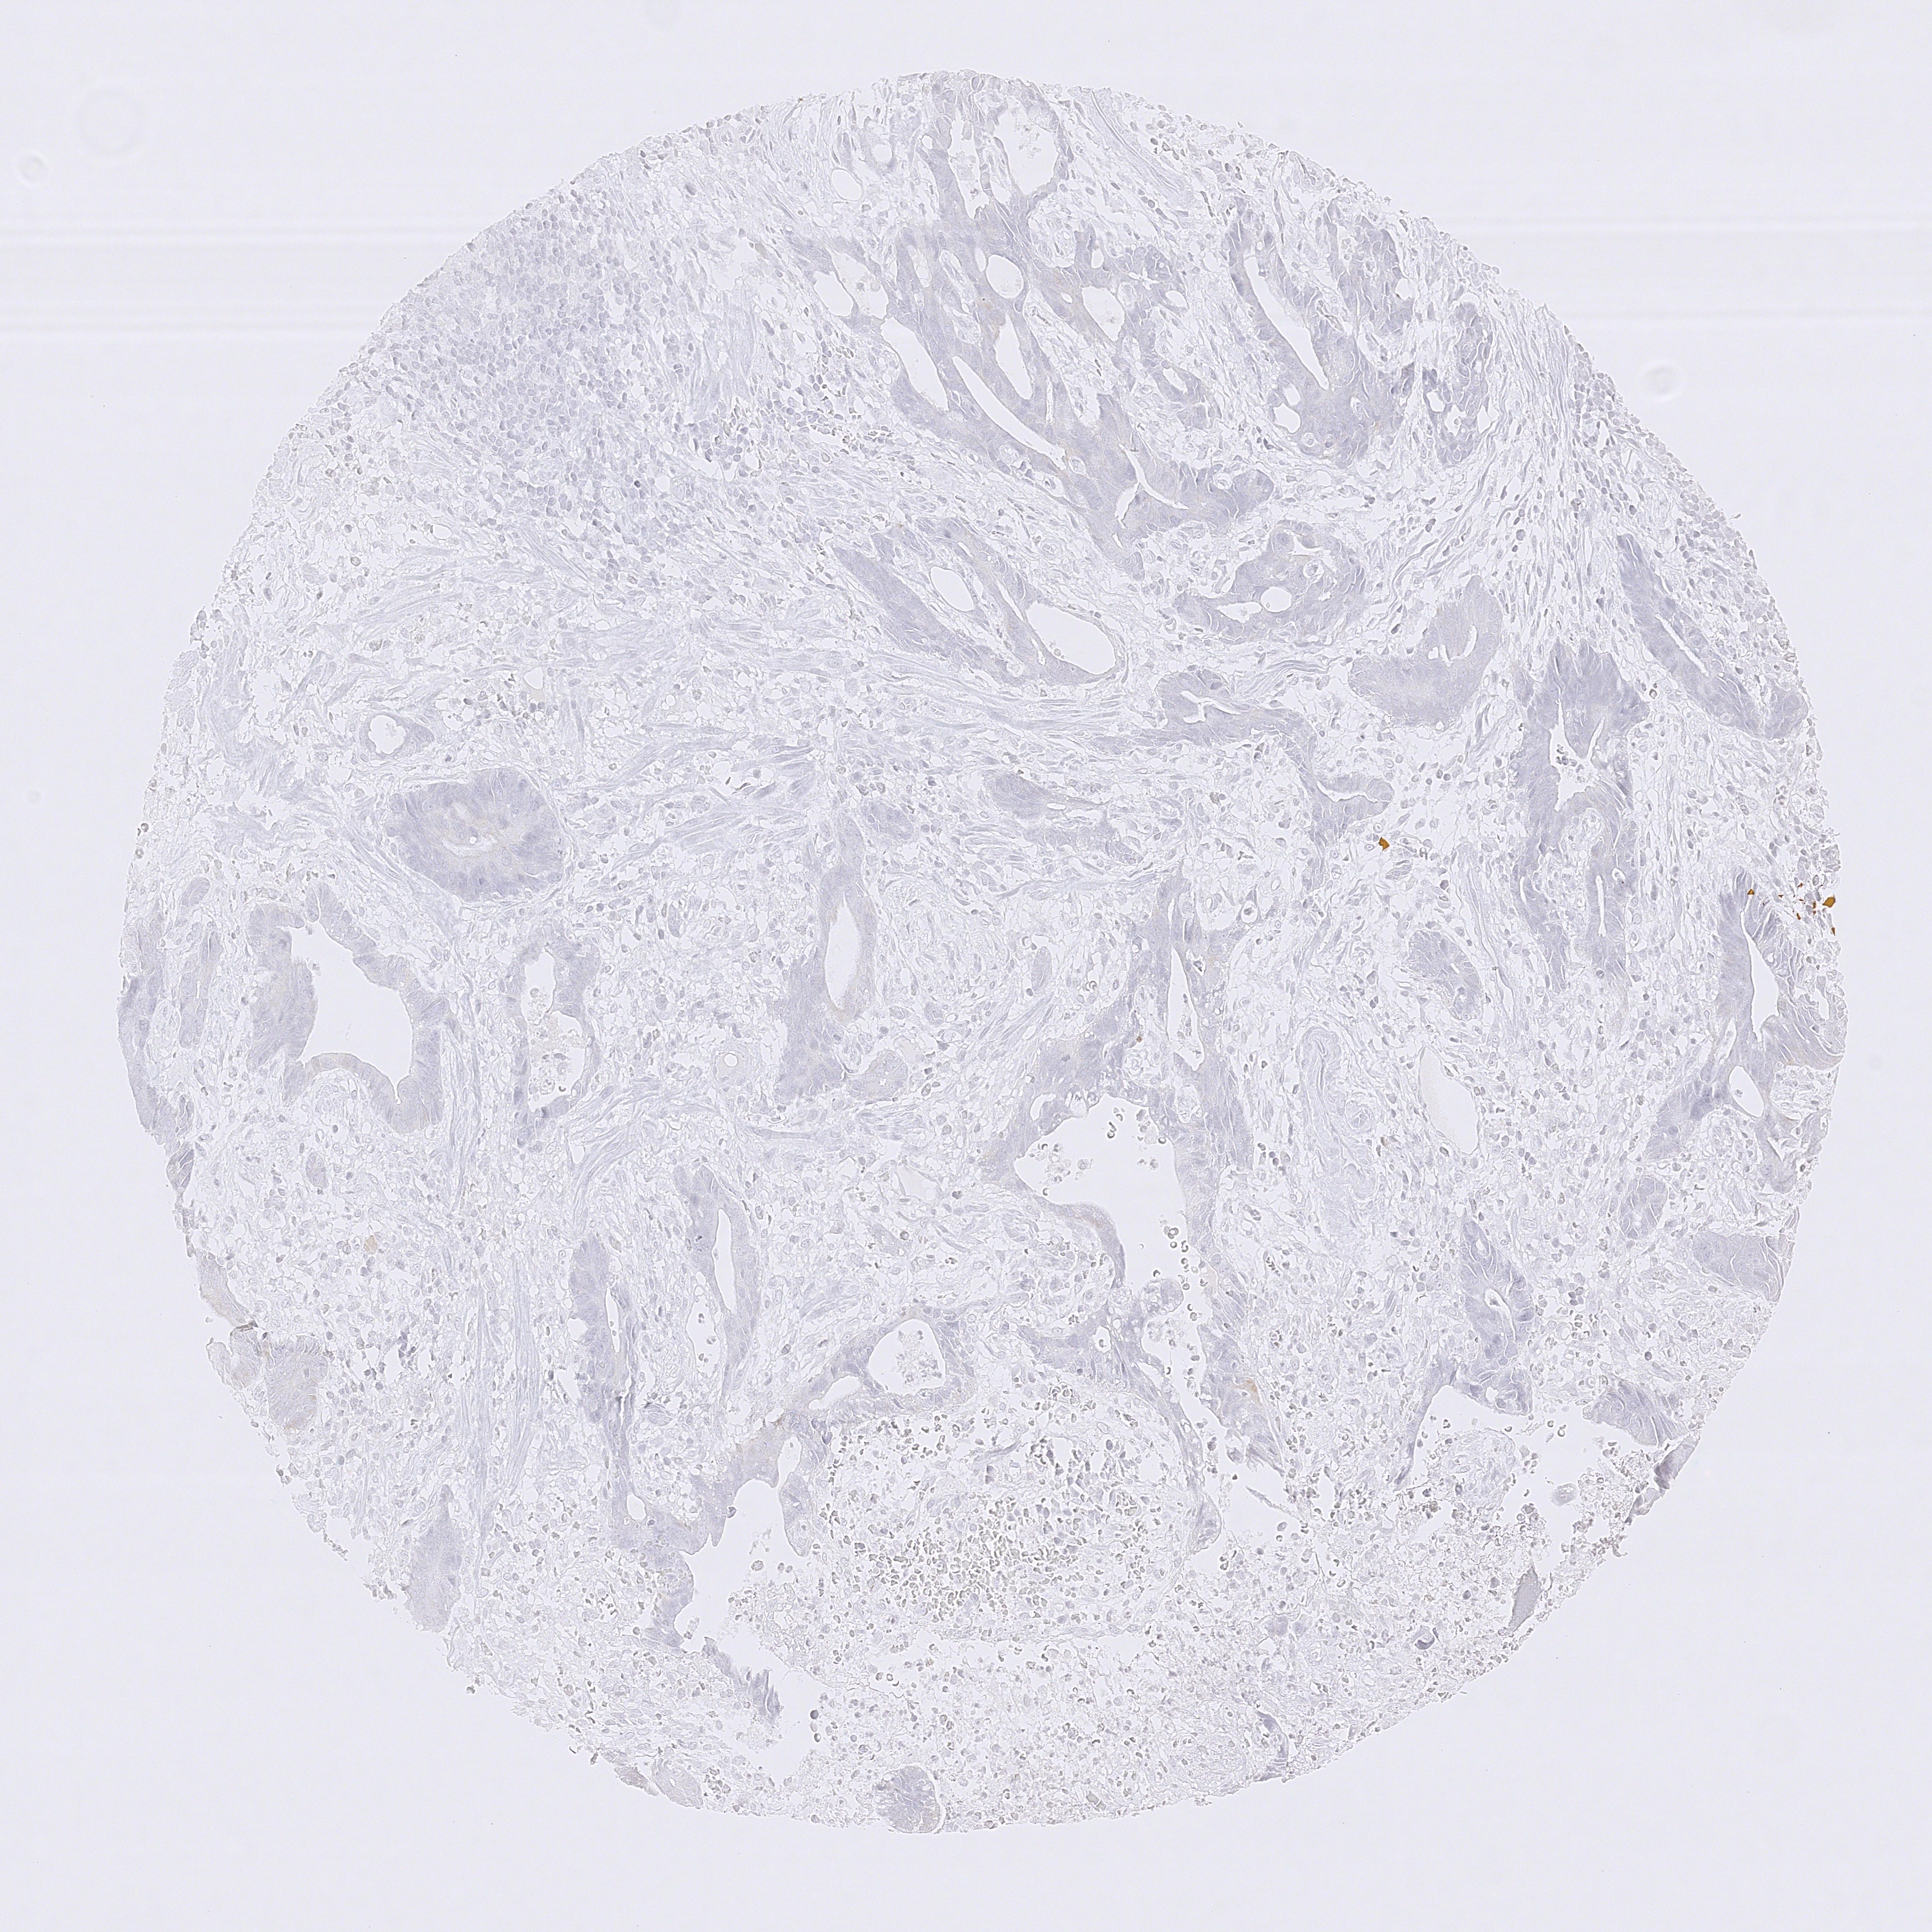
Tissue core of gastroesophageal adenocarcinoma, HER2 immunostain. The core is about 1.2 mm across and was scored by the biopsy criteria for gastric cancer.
HER2 score: 0
Interpretation: negative